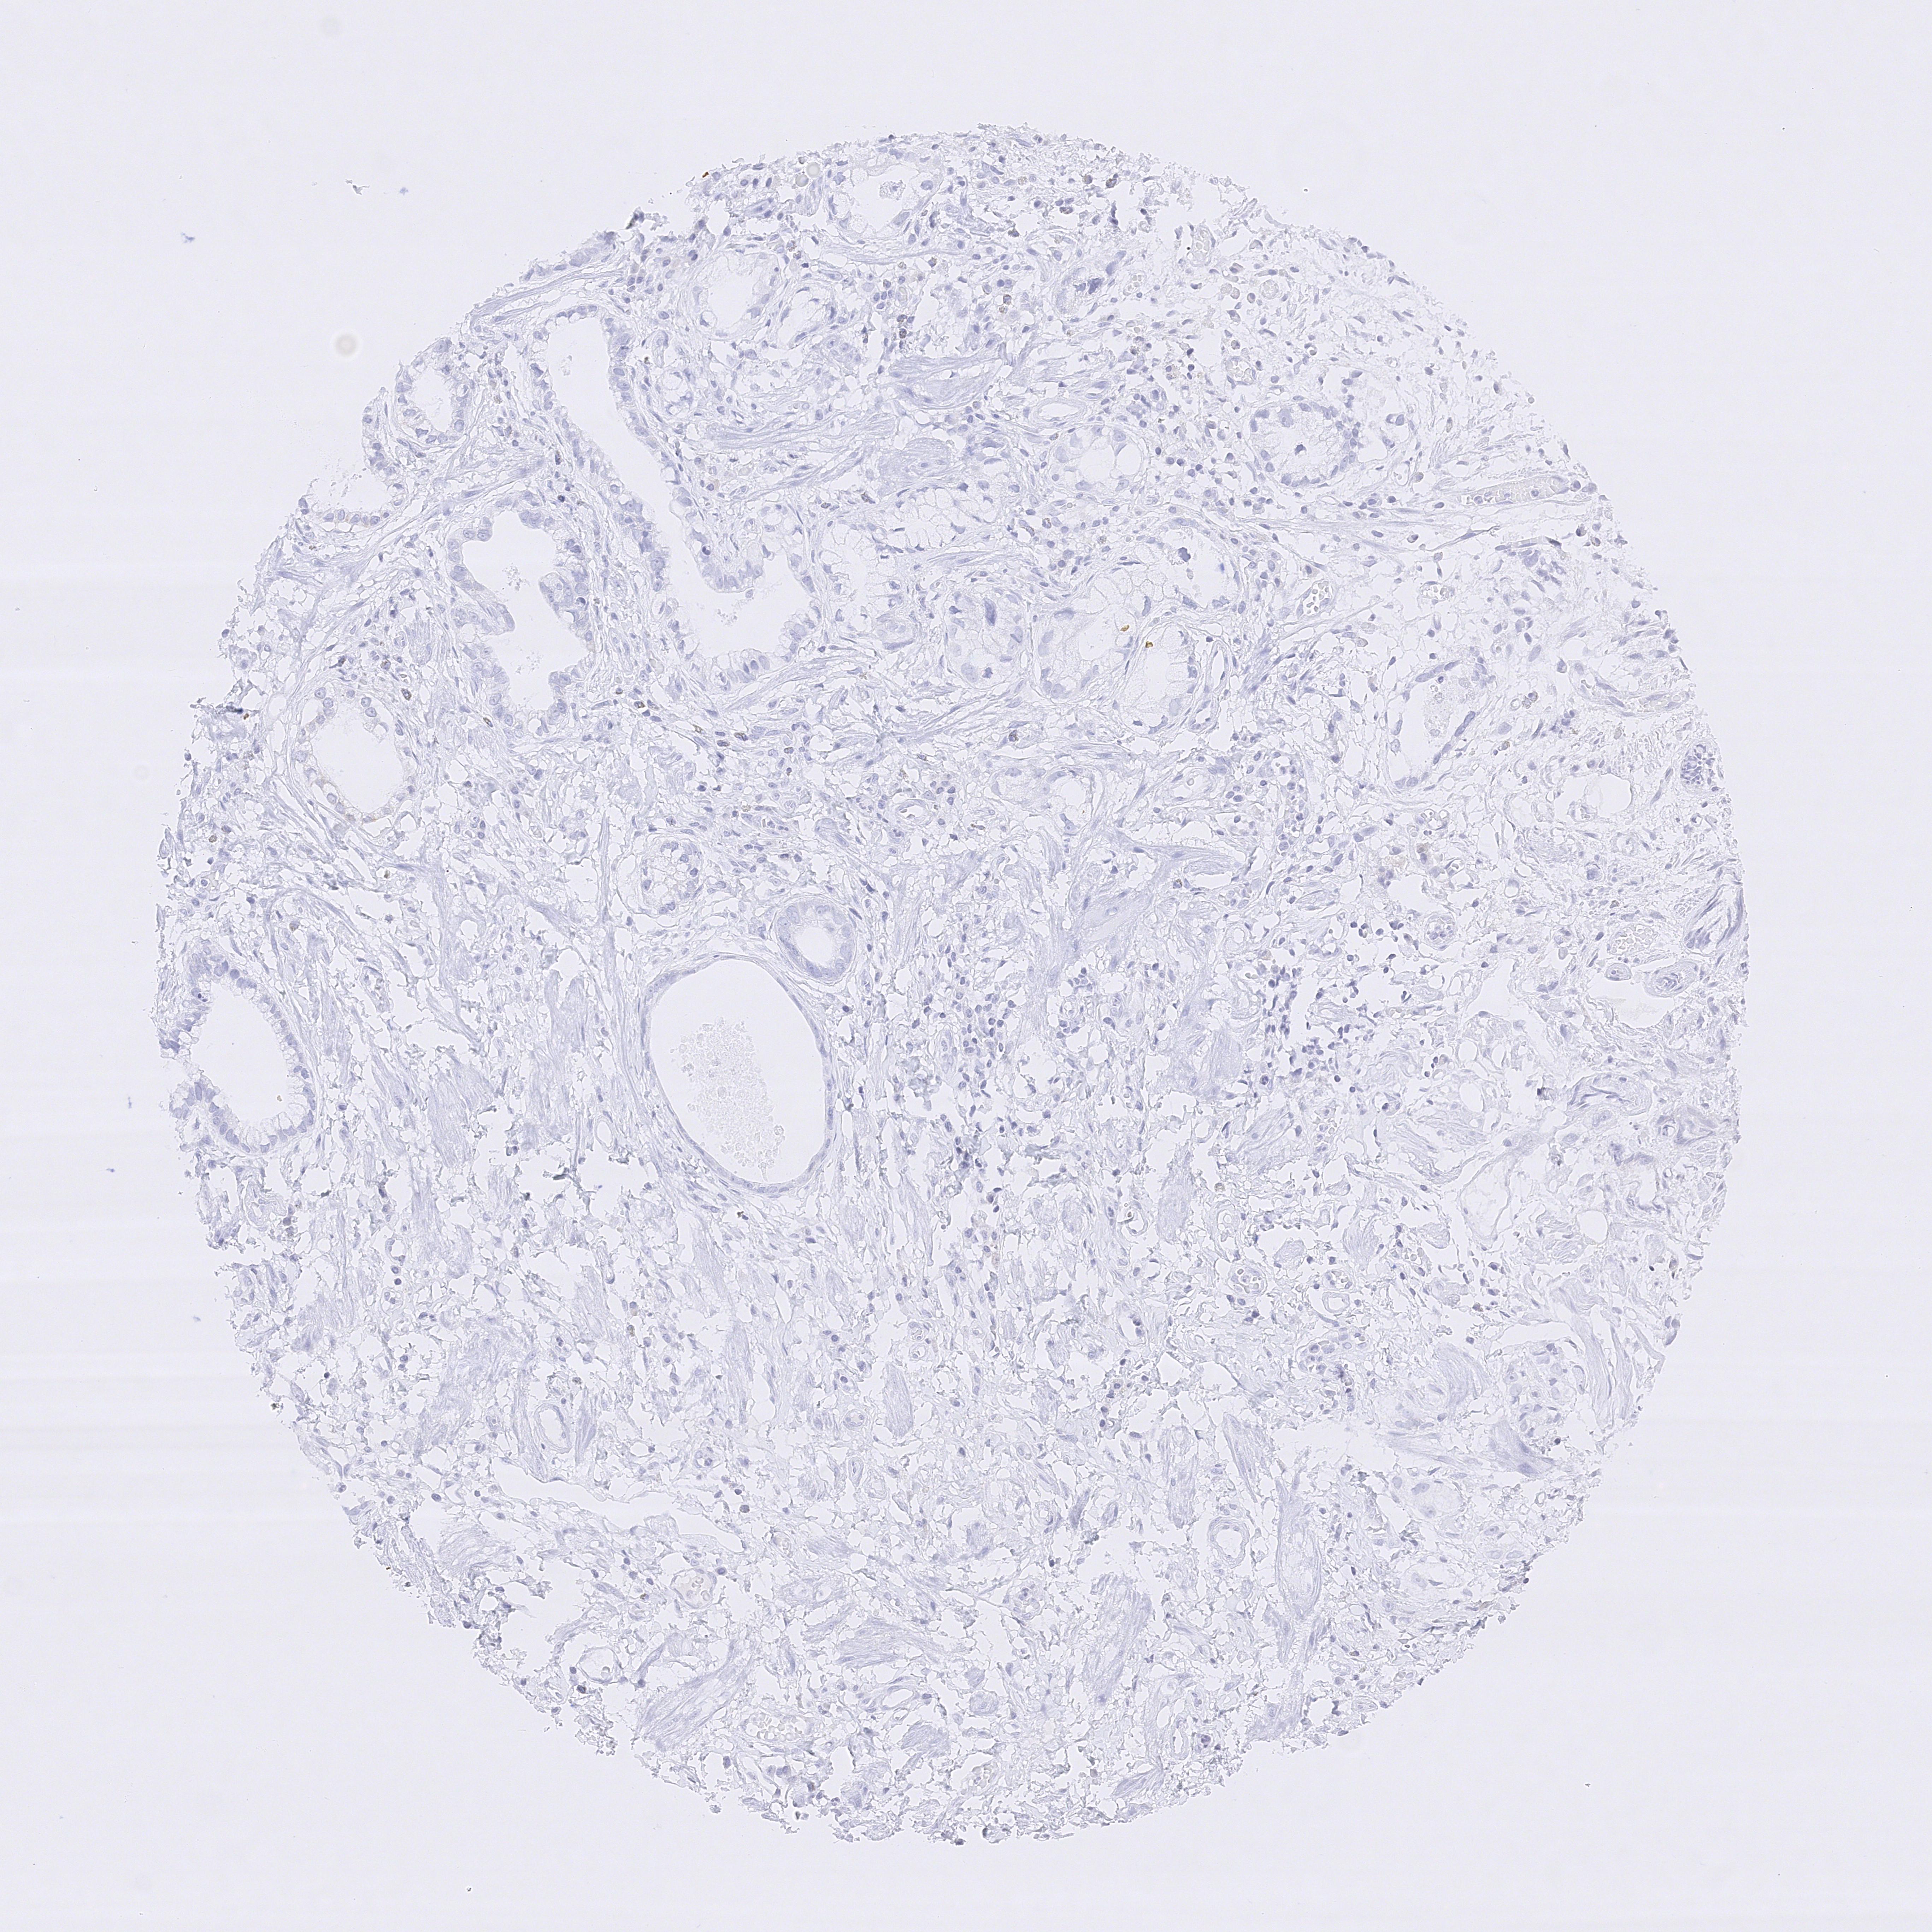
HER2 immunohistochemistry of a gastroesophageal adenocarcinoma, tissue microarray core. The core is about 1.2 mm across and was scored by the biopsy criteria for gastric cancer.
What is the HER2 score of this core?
HER2 IHC score: 0, negative. This score means no membrane staining, or staining in fewer than 5 tumor cells.